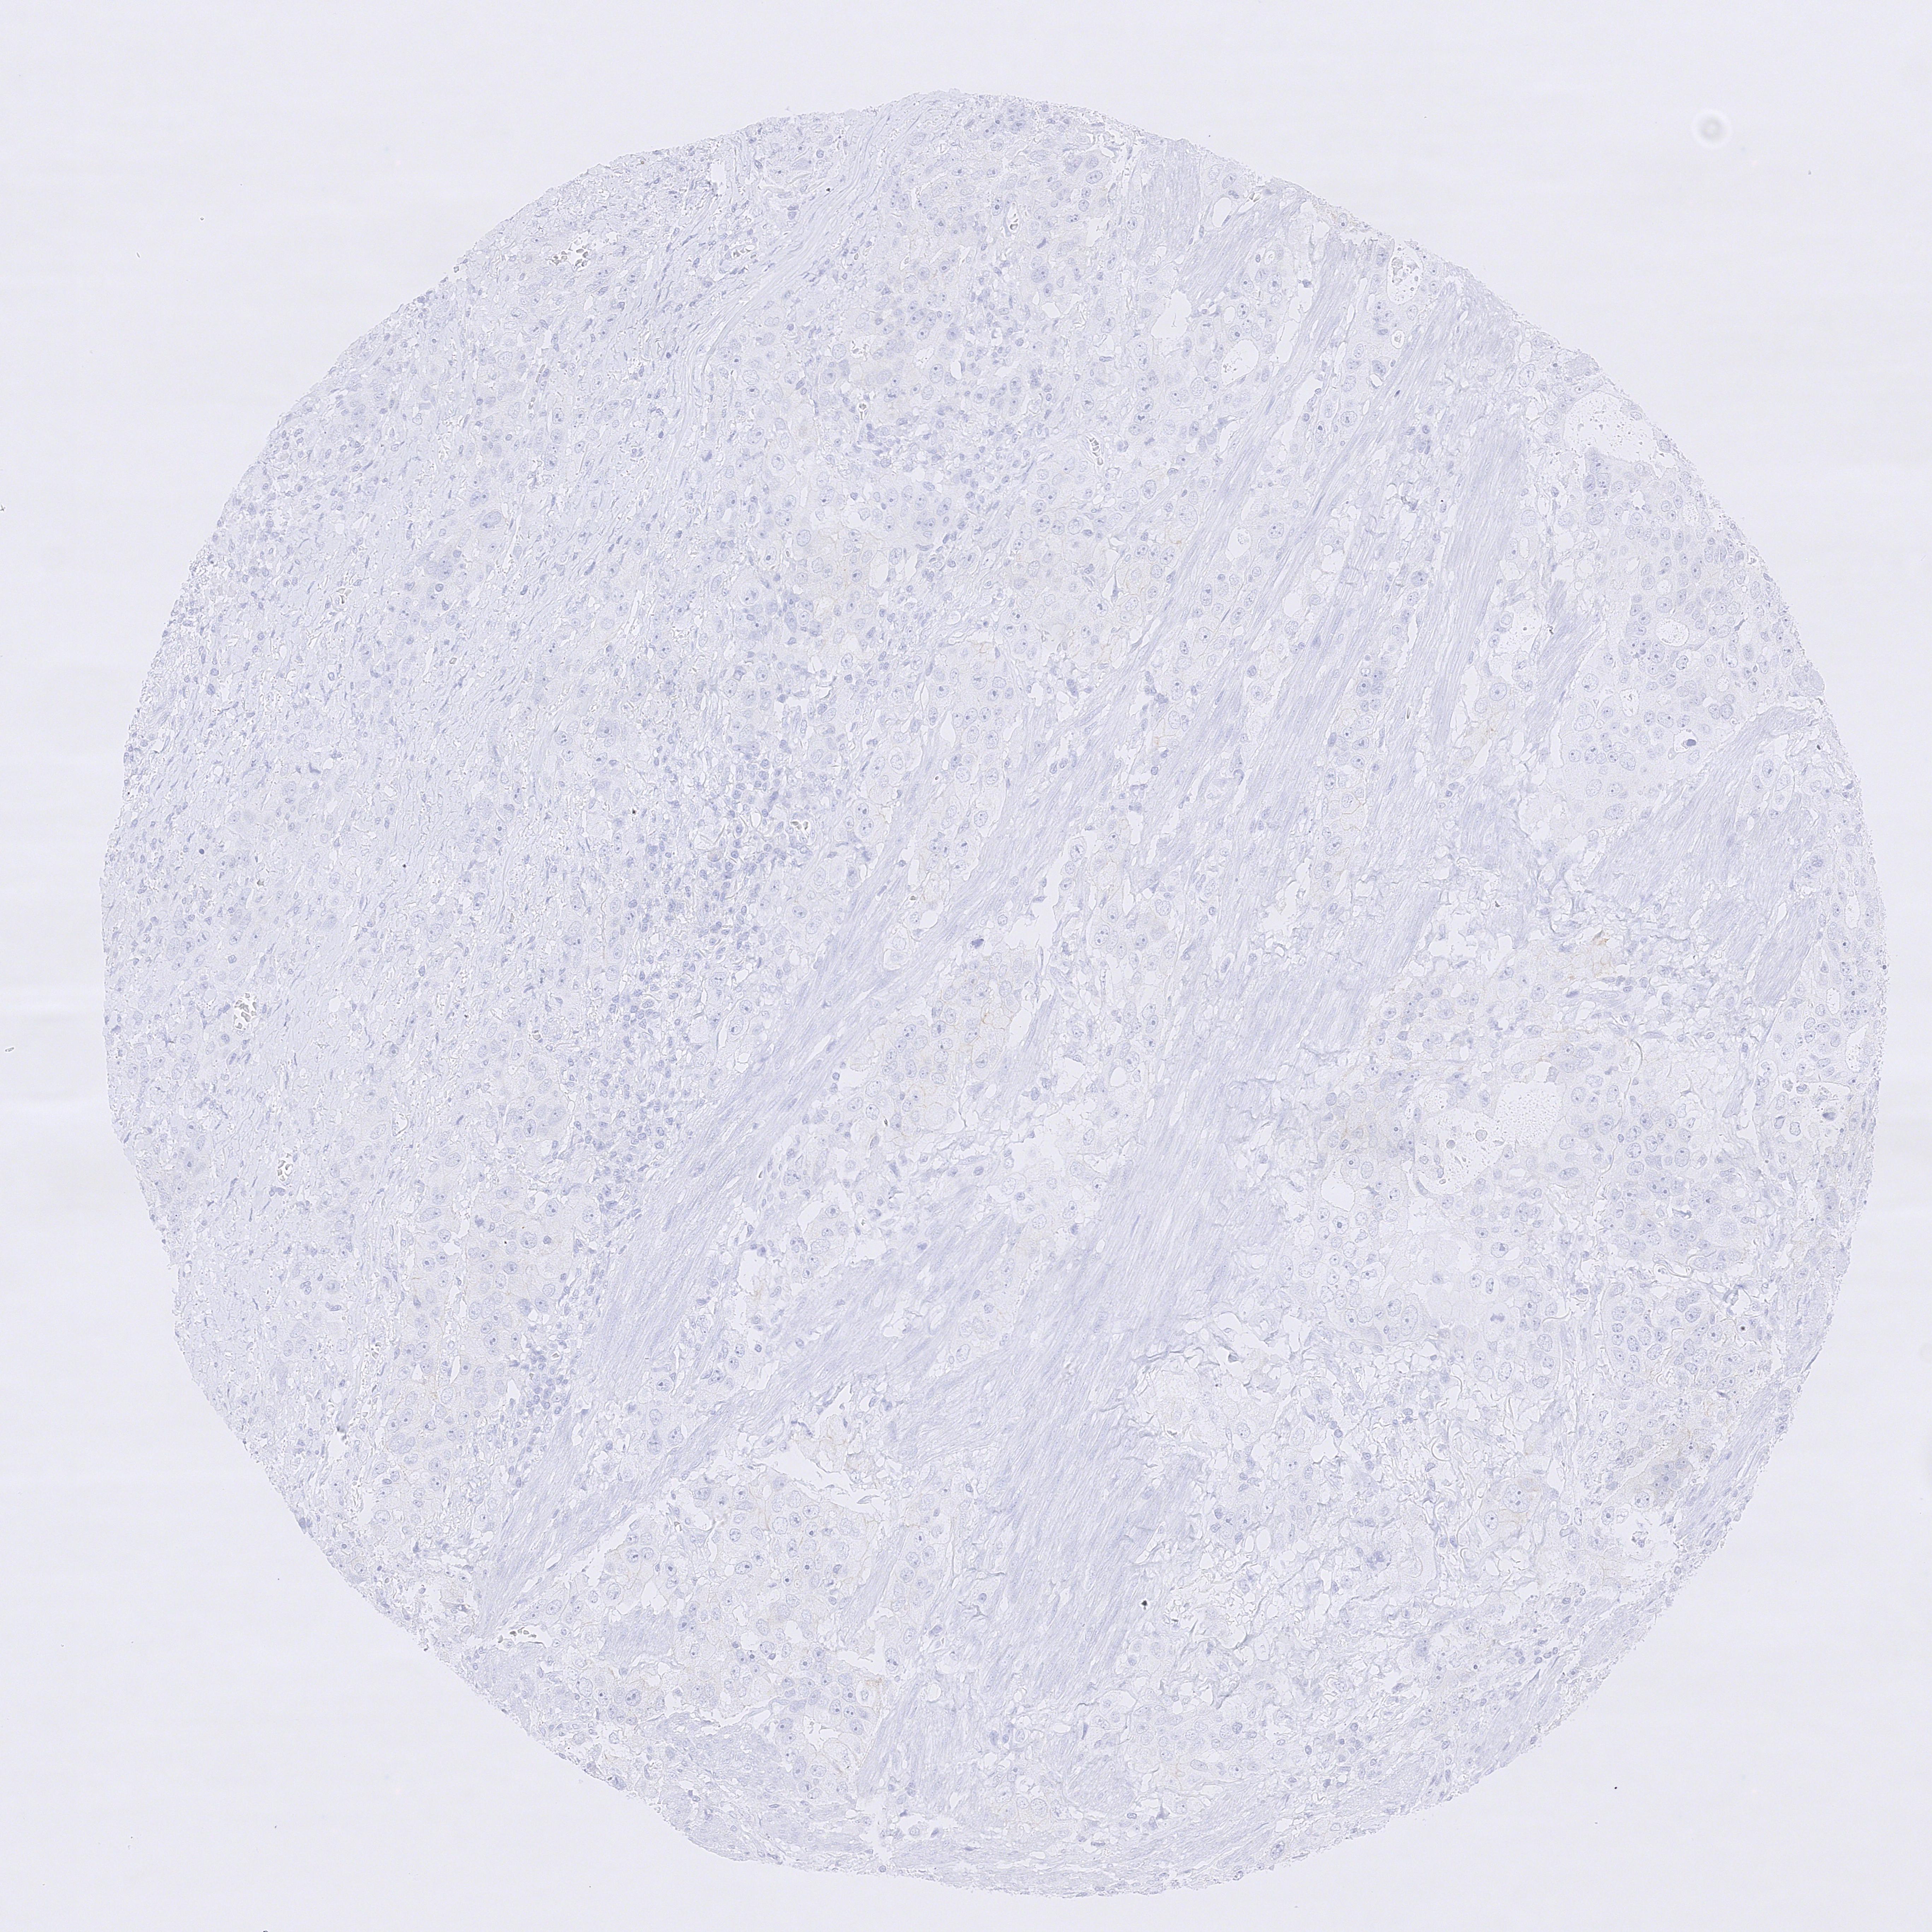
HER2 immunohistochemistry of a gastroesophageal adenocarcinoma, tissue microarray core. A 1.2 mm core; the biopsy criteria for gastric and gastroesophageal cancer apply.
HER2 IHC score: 0
Interpretation: negative